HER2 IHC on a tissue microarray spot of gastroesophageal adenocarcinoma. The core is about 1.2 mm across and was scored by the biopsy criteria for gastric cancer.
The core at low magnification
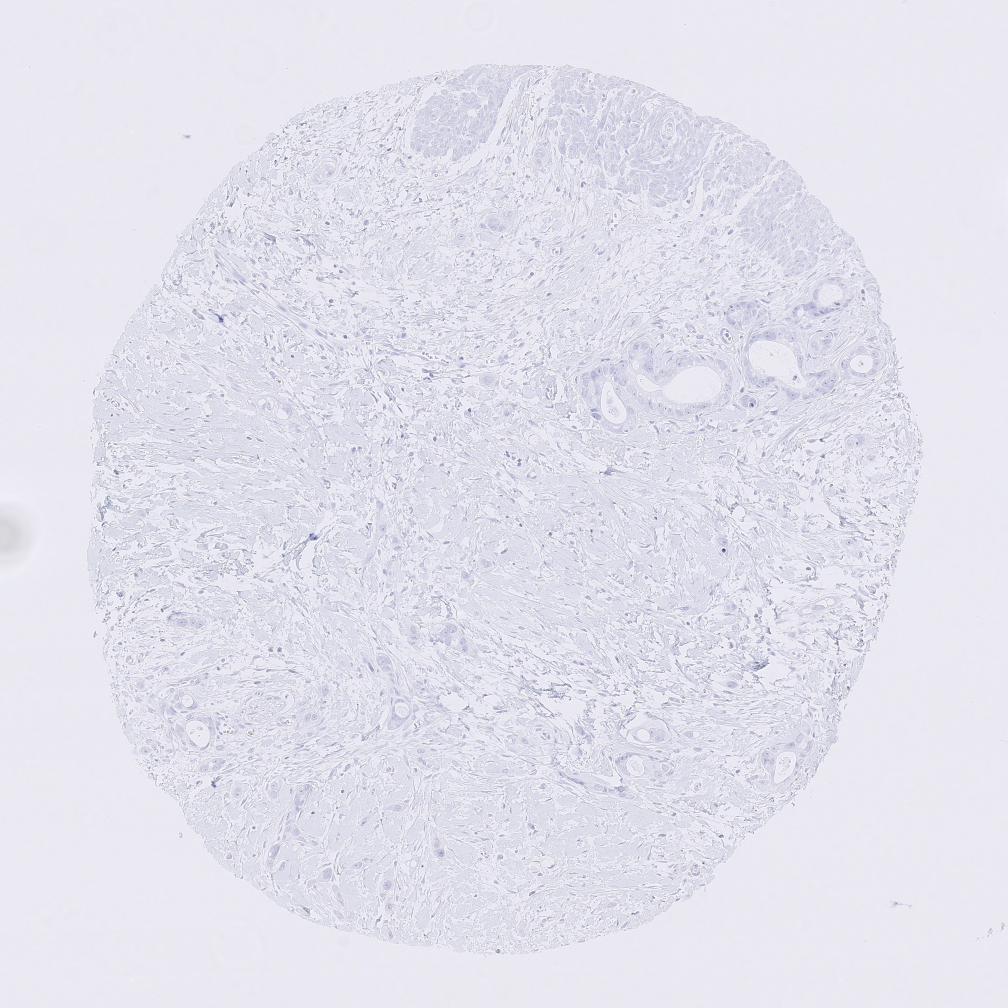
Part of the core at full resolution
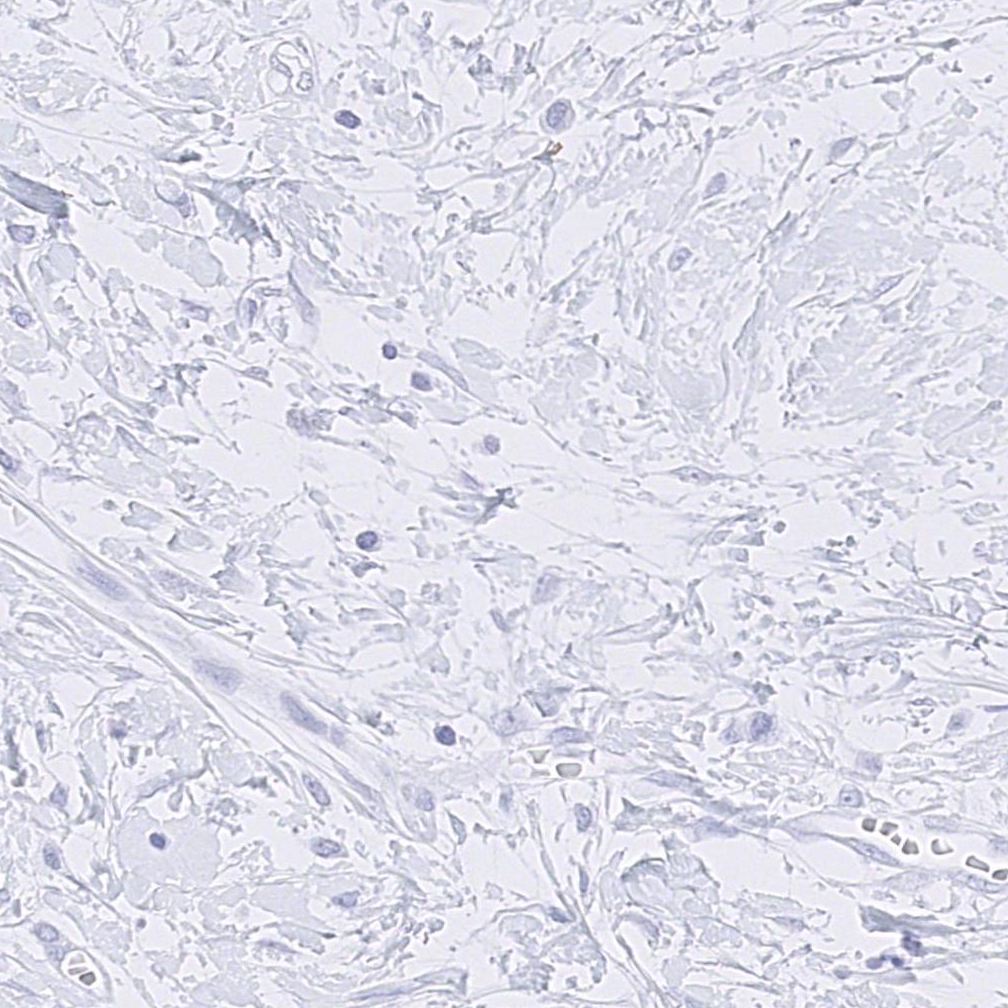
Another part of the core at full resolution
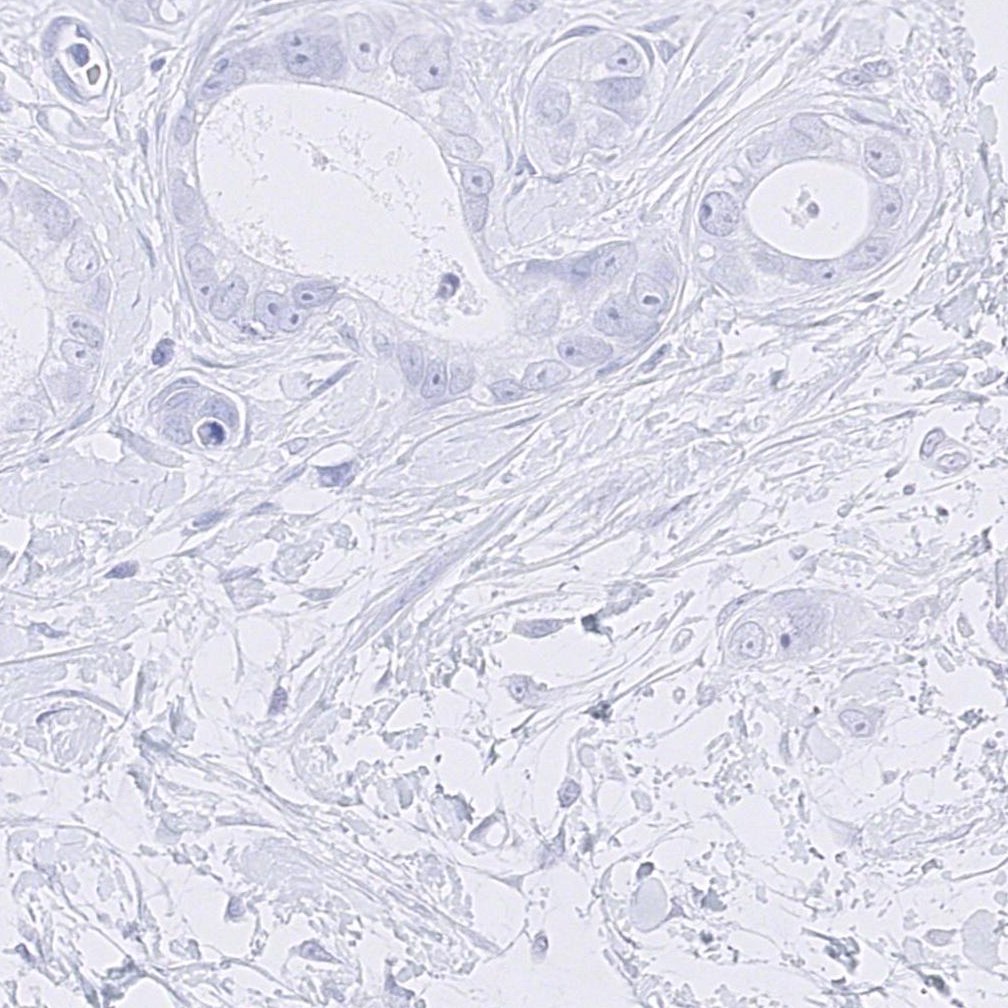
HER2 IHC score: 0
Interpretation: negative